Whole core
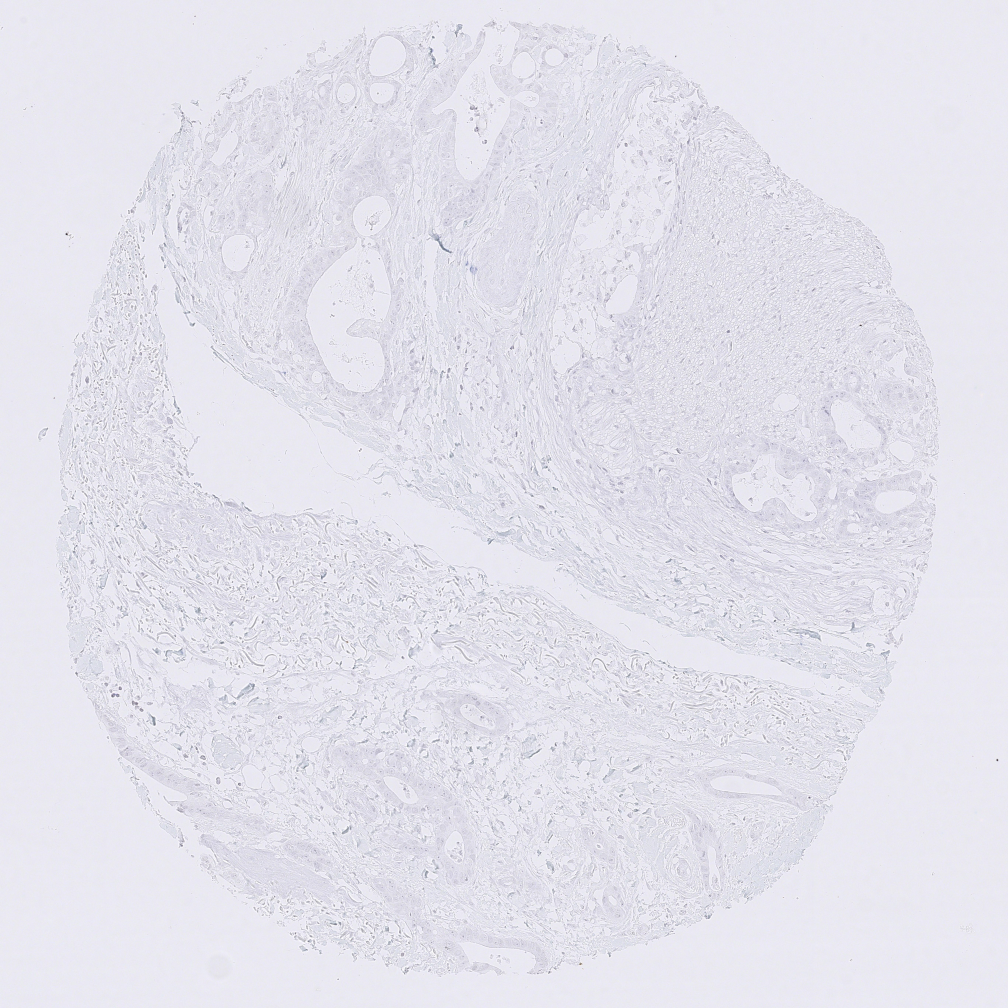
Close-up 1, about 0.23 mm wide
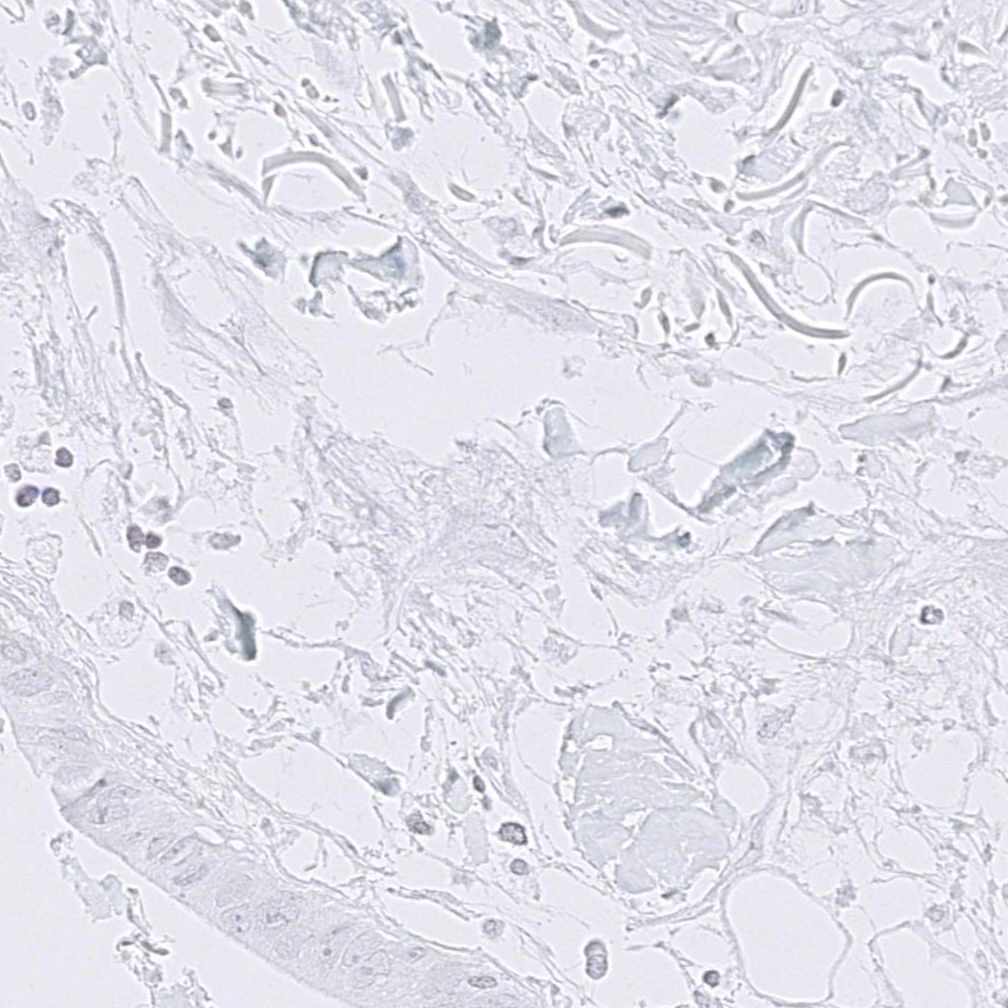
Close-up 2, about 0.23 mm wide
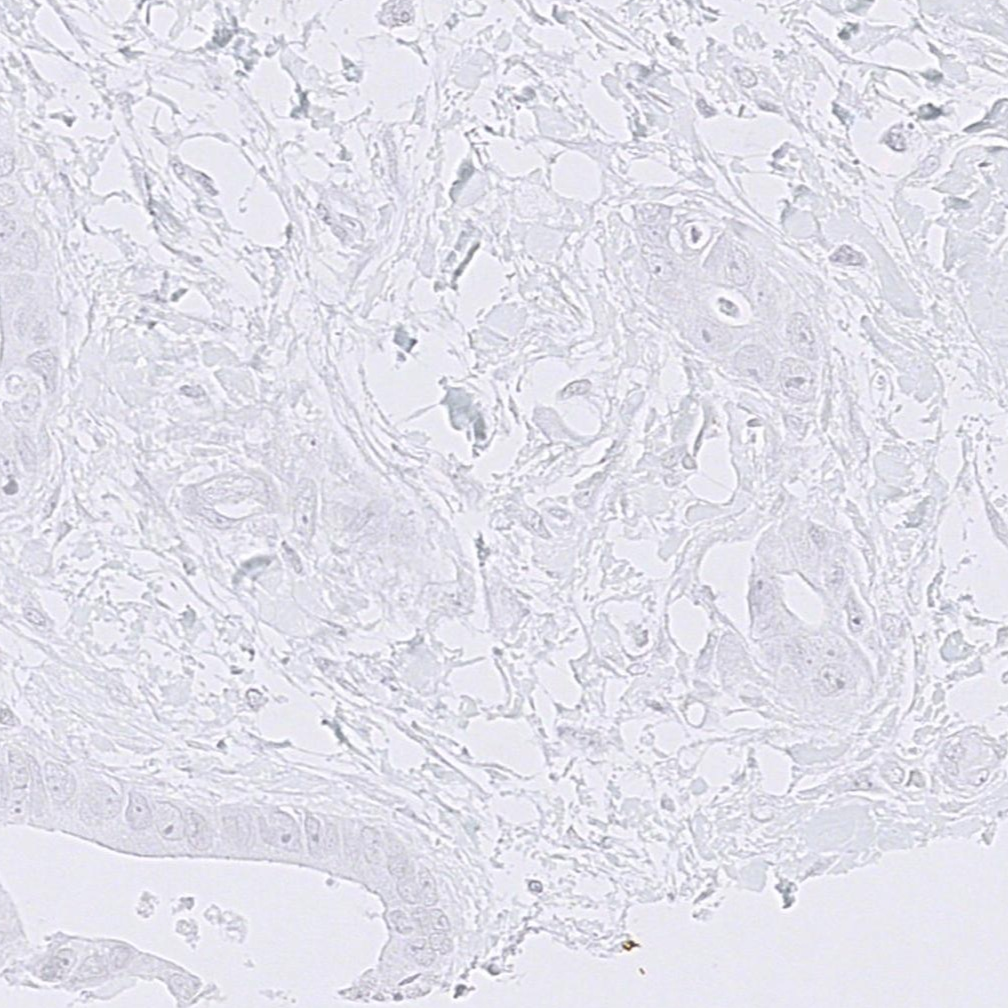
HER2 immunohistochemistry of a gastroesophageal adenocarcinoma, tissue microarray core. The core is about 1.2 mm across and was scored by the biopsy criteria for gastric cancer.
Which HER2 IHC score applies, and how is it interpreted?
HER2 IHC score: 0, negative. This score means no group of 5 or more tumor cells with membrane staining.